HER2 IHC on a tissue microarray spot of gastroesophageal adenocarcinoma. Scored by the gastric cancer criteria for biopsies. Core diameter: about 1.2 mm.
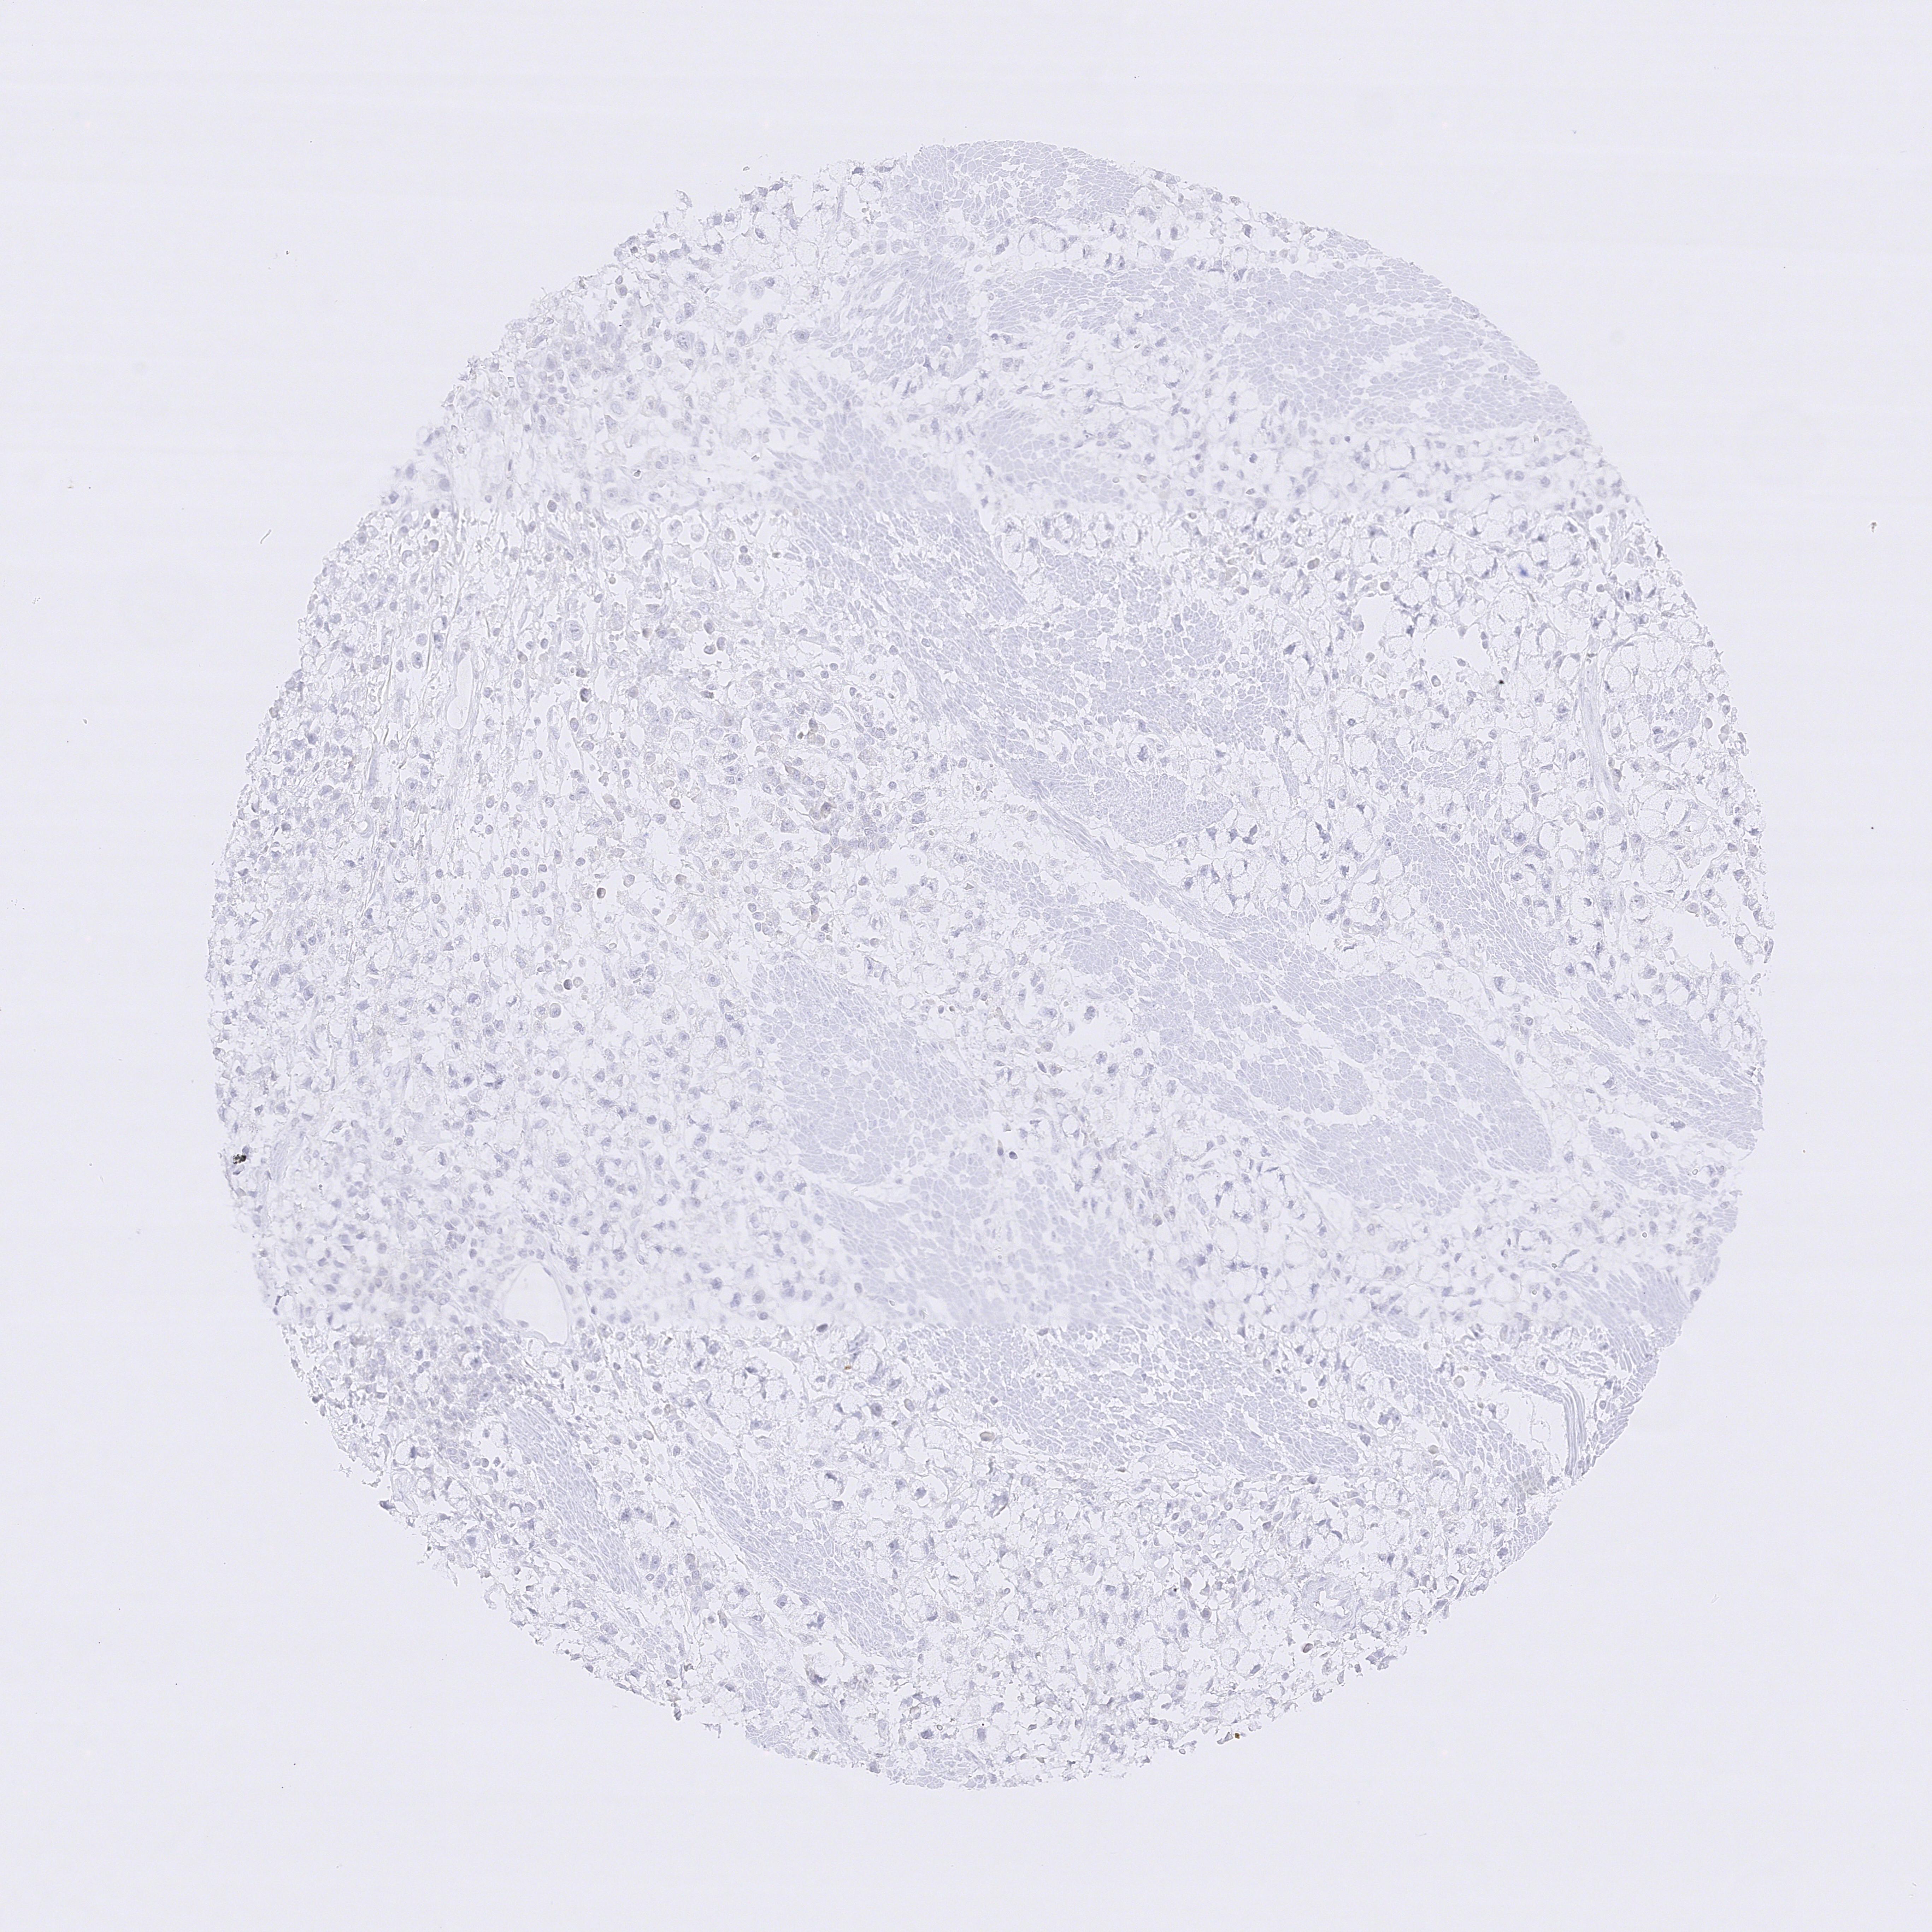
HER2 score 0, negative.